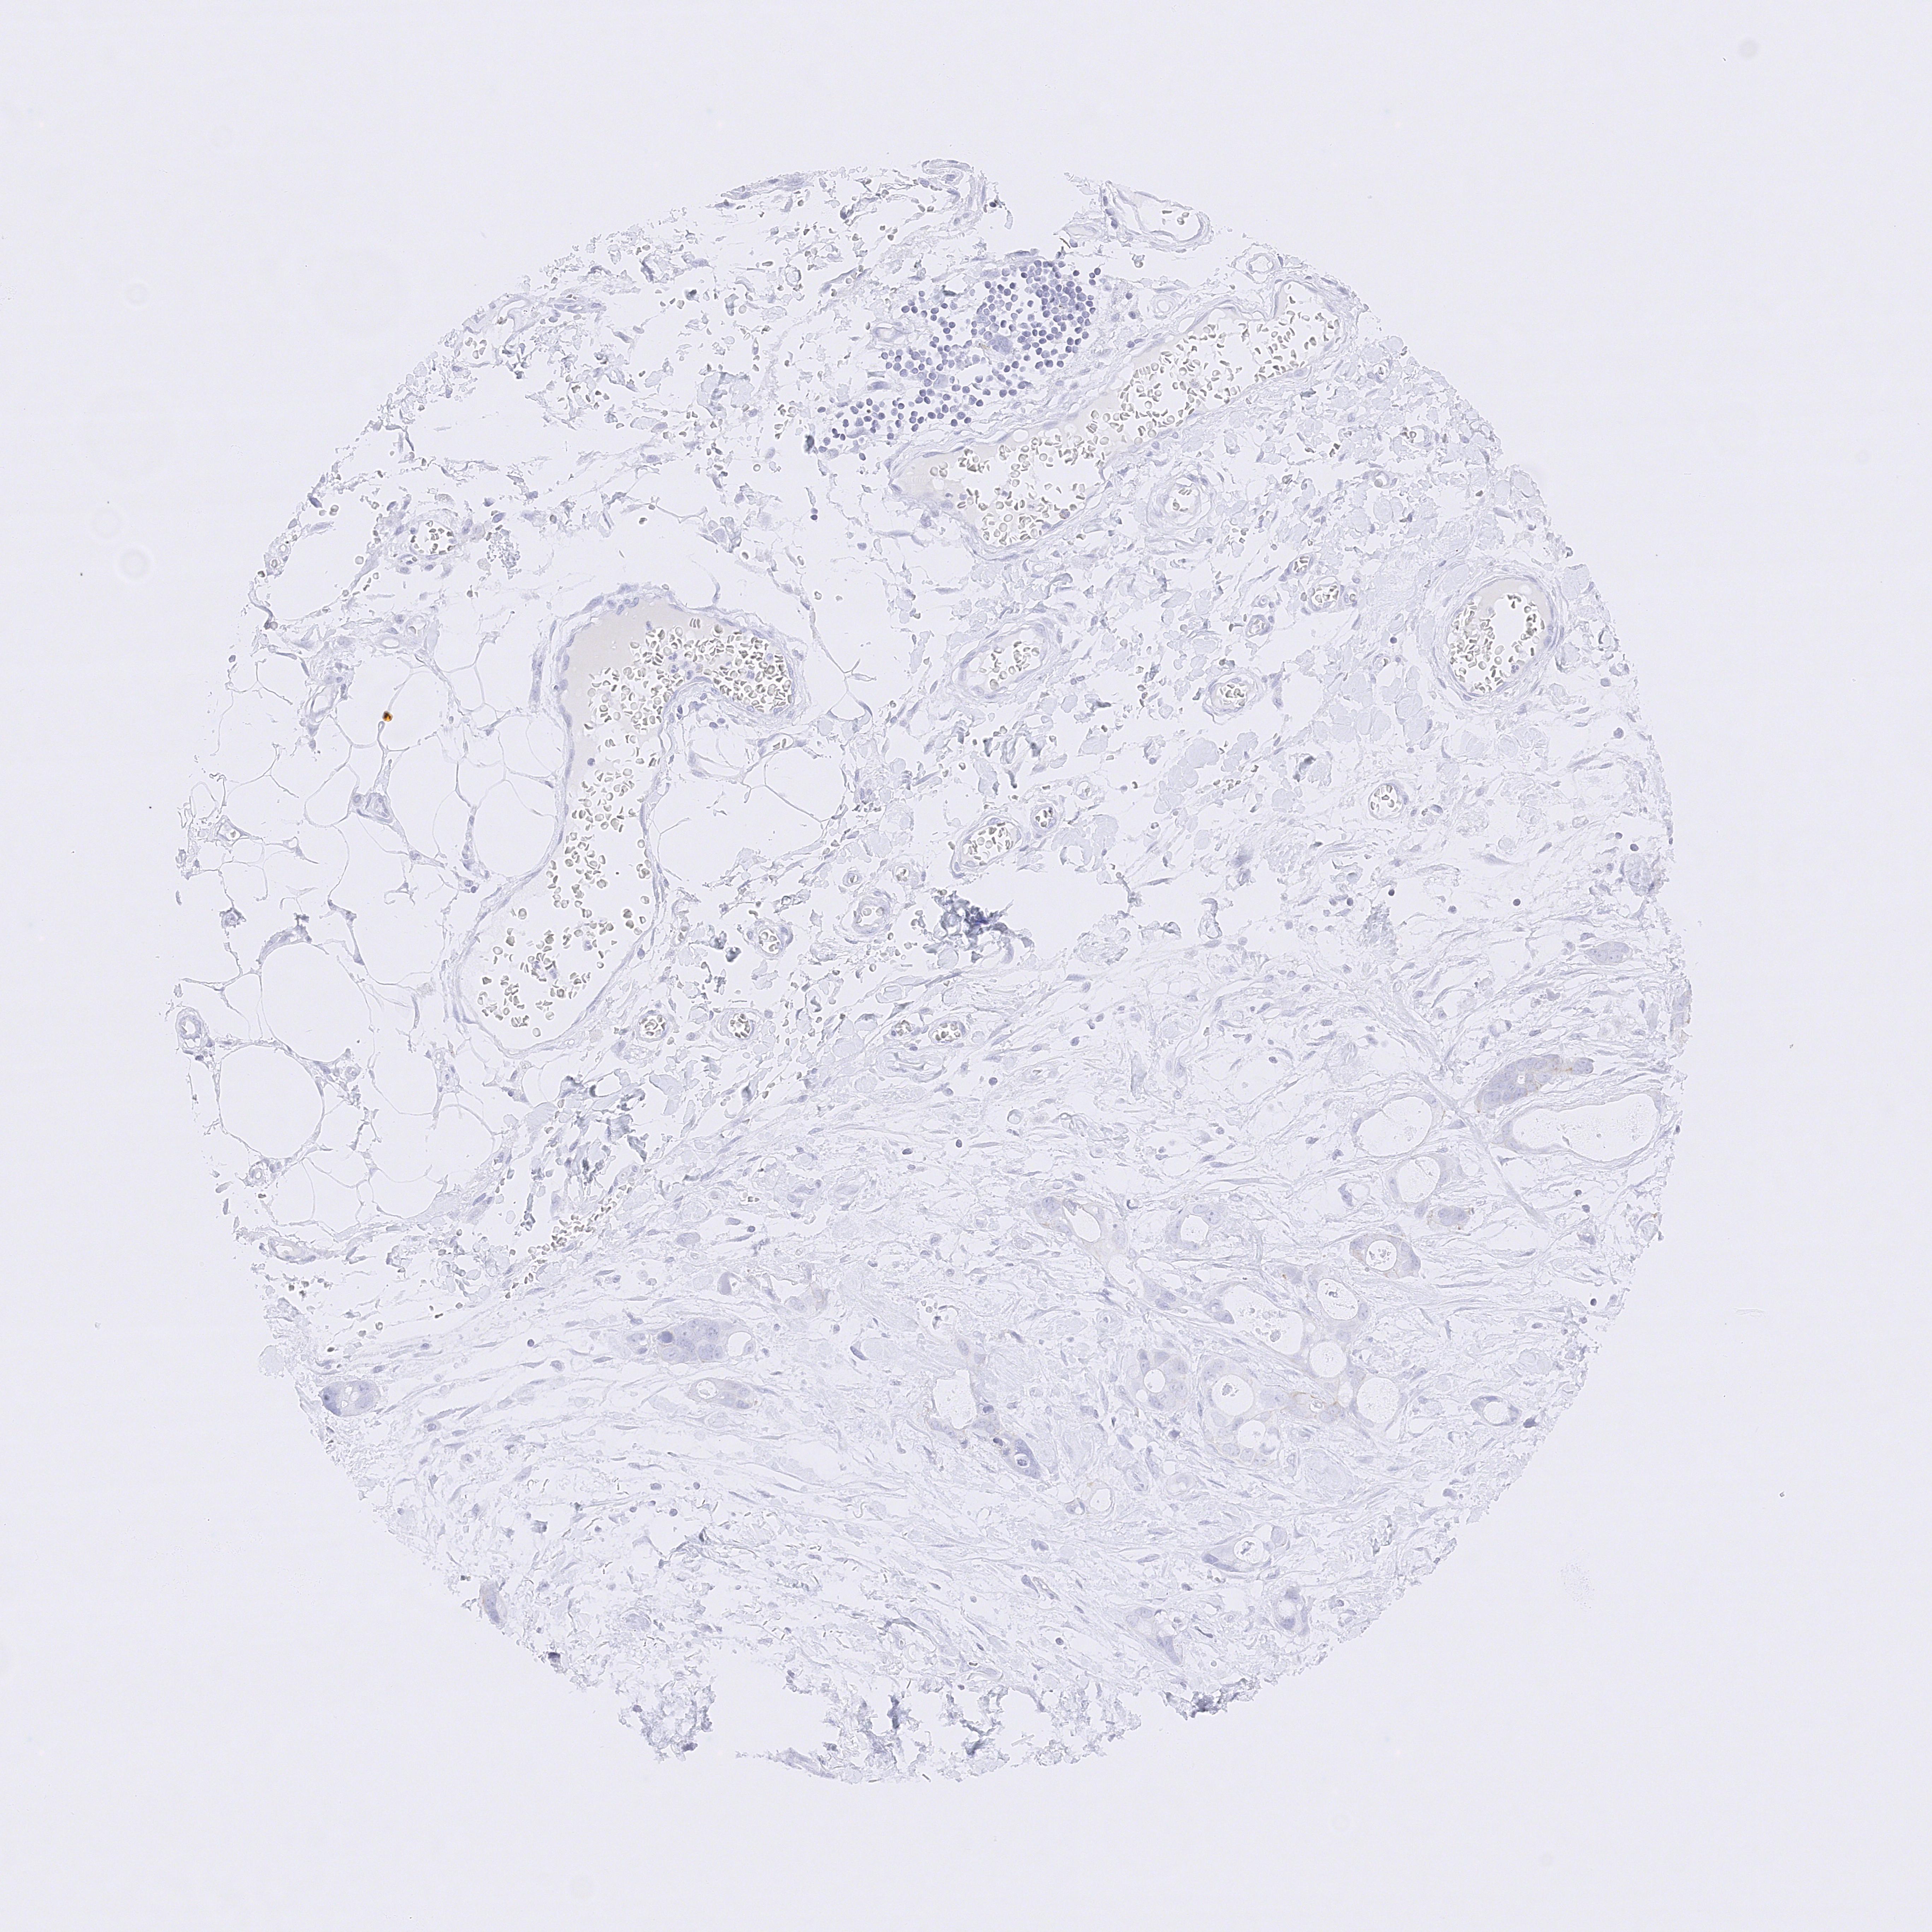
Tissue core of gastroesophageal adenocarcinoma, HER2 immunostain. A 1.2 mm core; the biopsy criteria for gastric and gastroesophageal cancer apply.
{"her2_ihc_score": "0", "interpretation": "negative"}